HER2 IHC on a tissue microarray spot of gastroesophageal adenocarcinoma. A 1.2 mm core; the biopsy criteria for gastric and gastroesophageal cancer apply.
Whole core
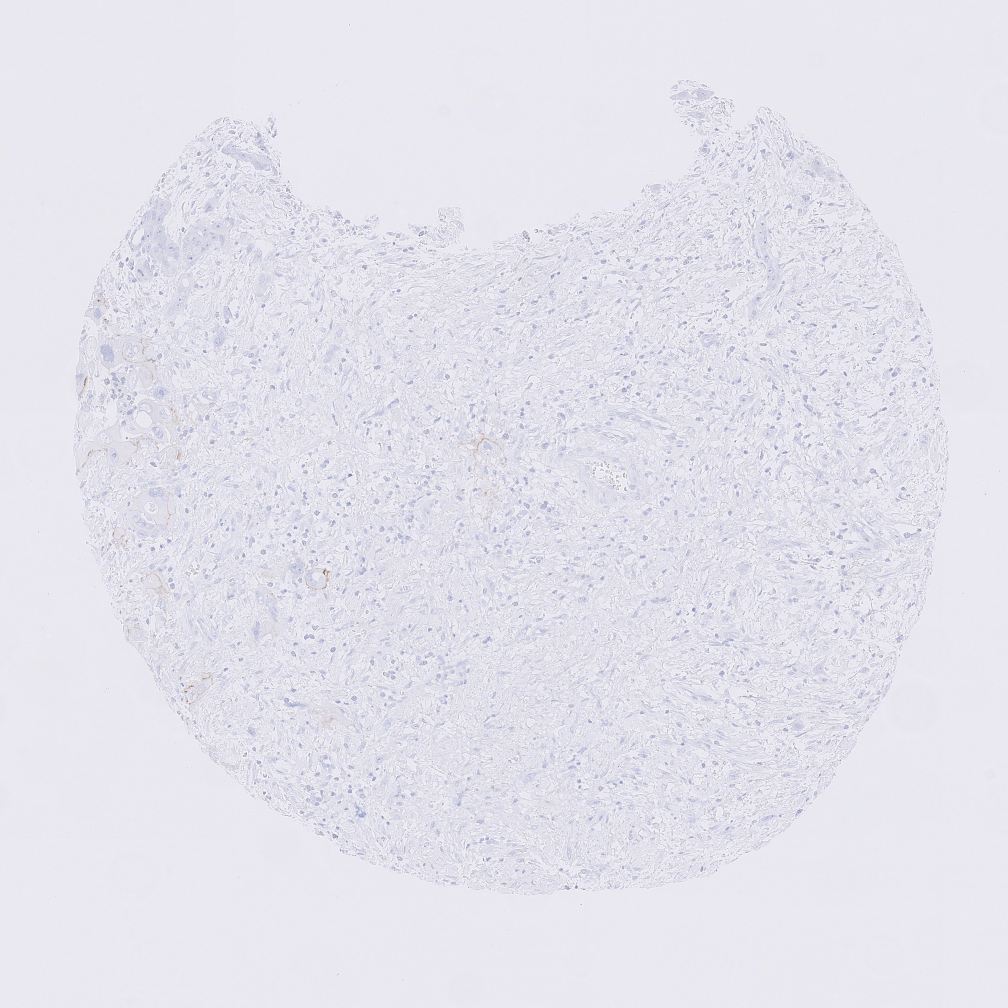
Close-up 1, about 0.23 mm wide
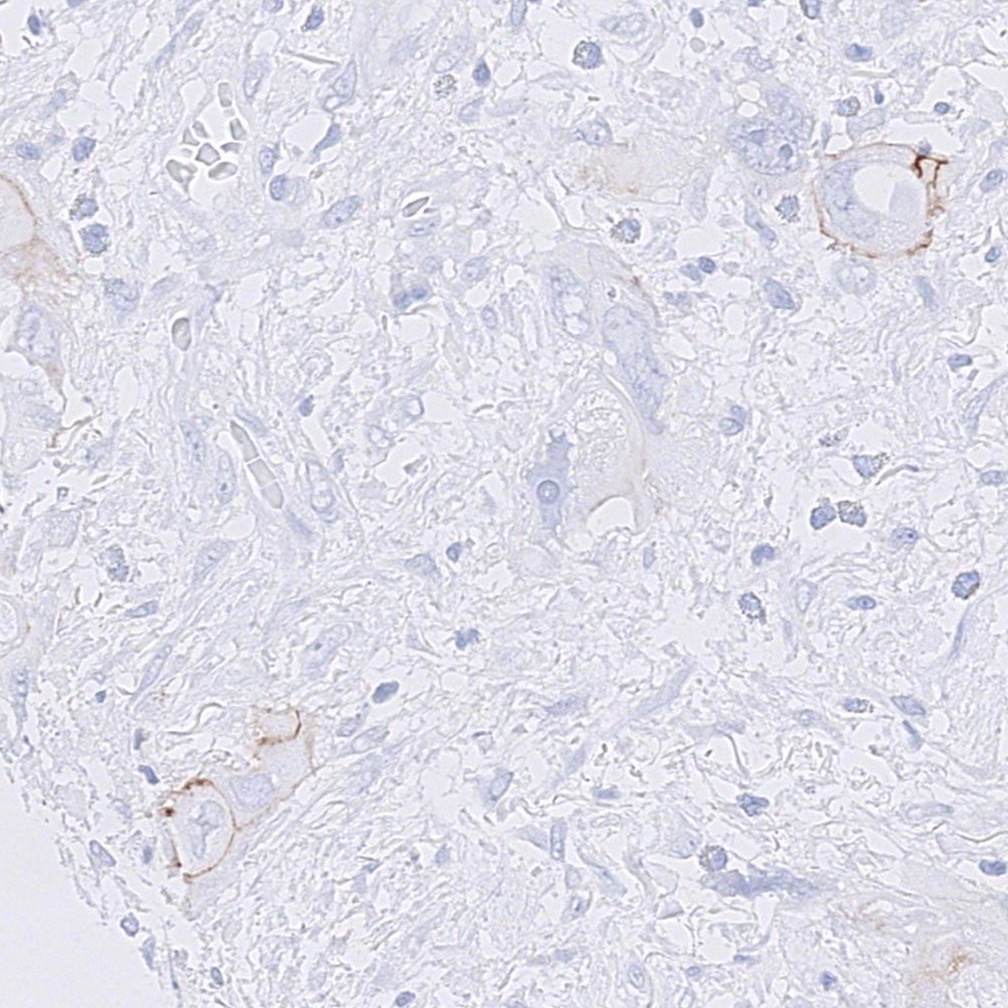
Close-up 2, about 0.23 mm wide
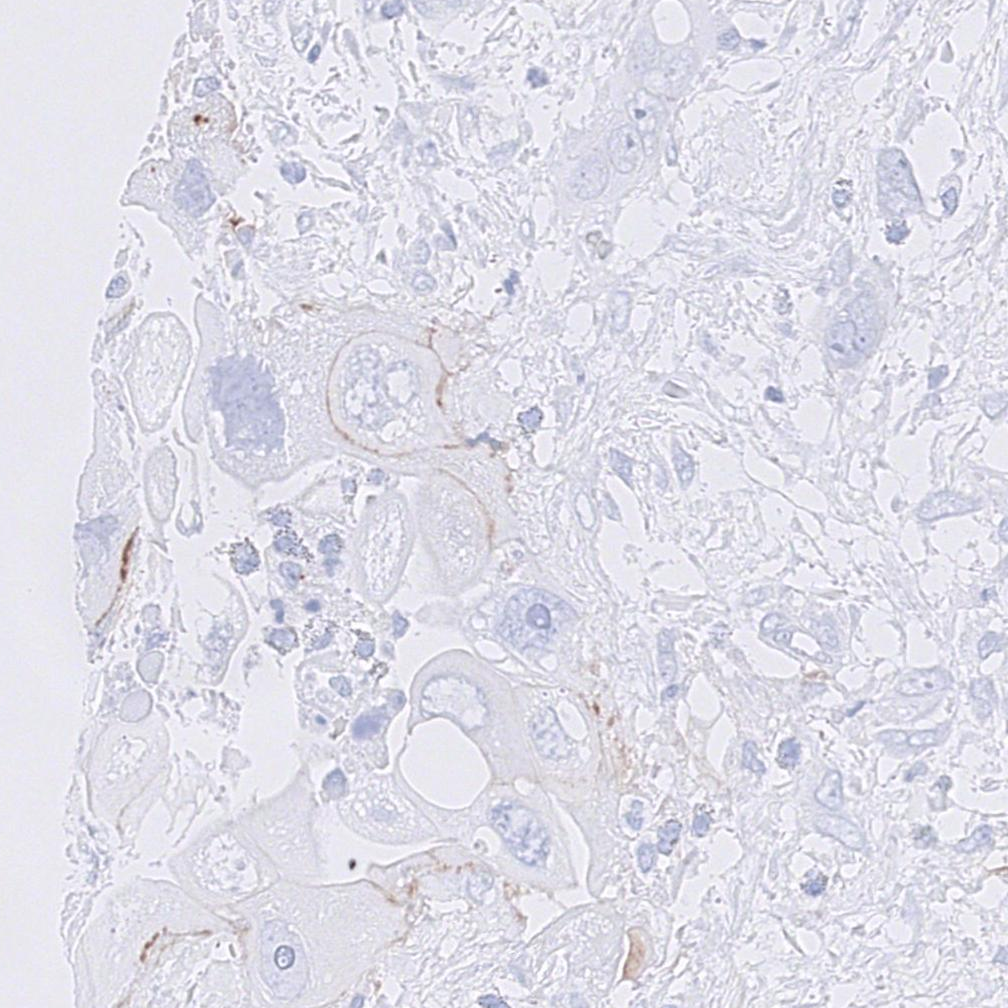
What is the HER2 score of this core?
HER2 IHC score: 1+, negative. This score means very weak membrane staining in a group of at least 5 tumor cells.